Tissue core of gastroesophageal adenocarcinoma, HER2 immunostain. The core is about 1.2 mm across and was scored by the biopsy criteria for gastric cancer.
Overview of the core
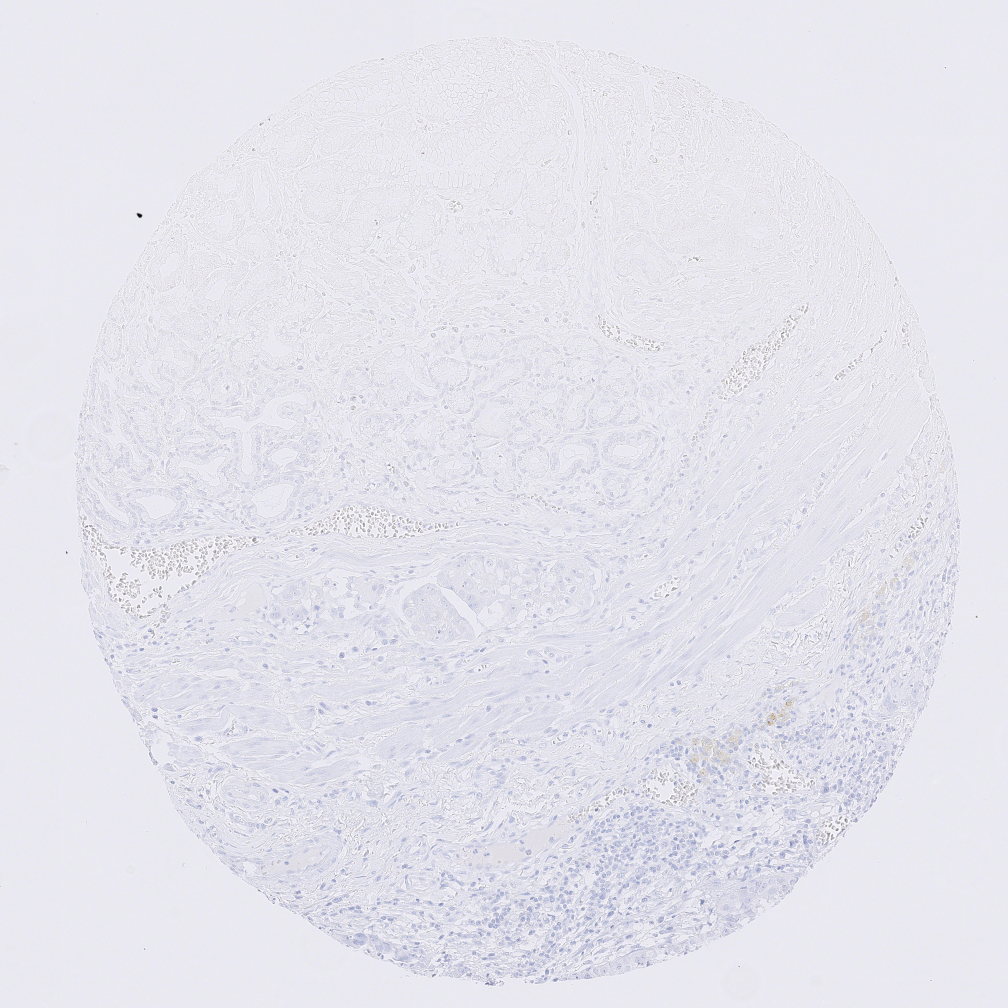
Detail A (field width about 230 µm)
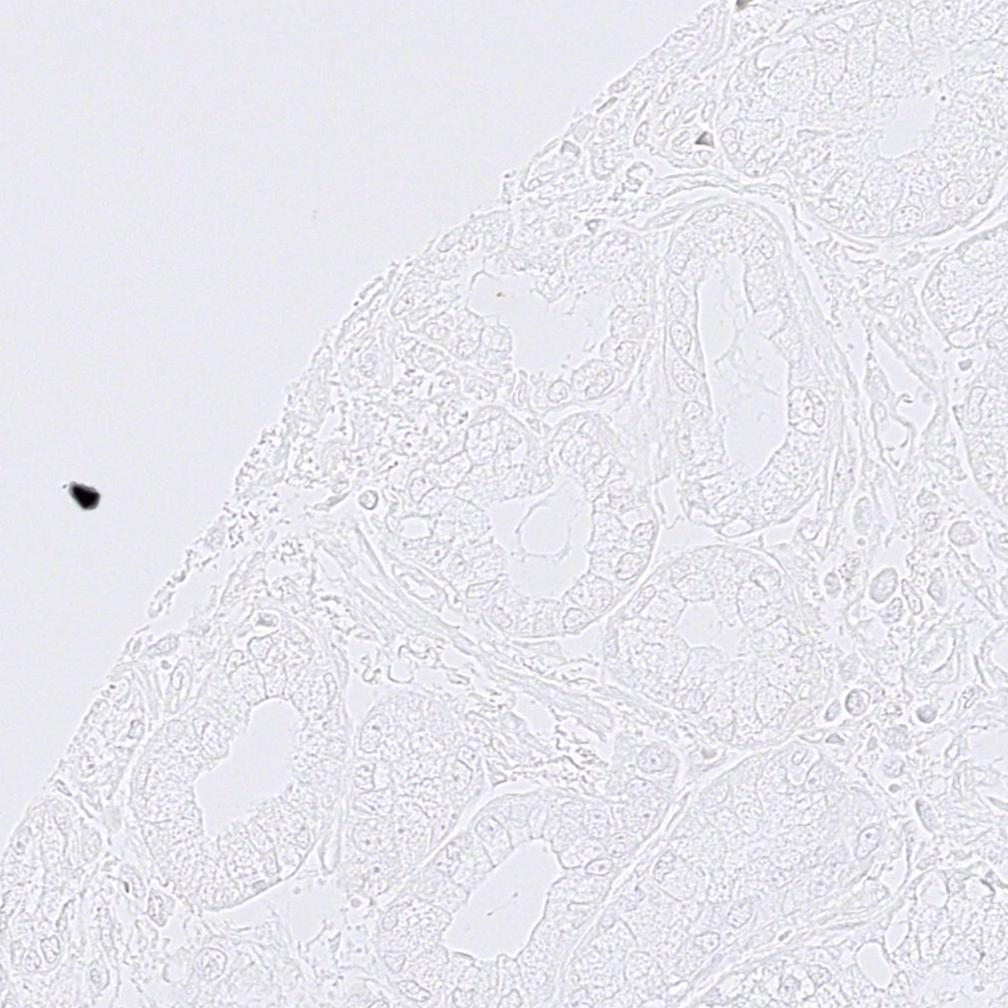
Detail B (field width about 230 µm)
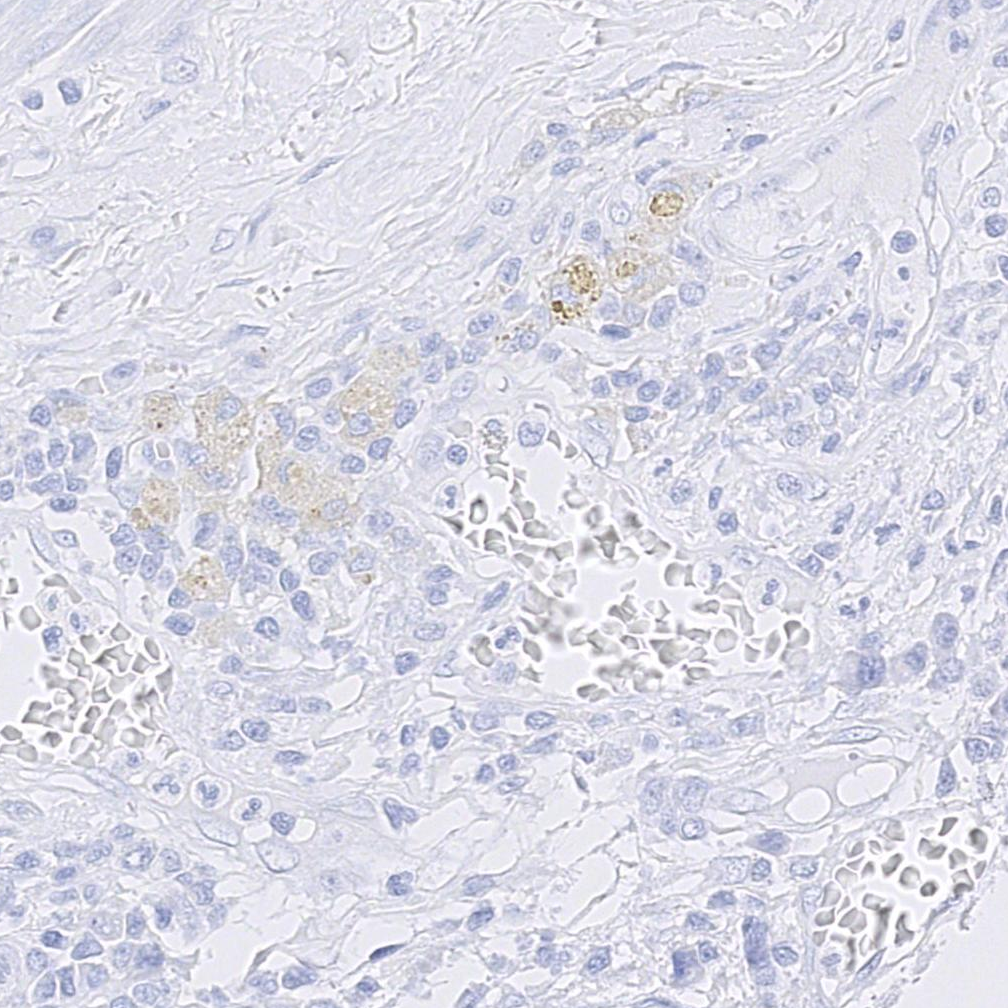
HER2 IHC score 0, defined as no membrane staining, or staining in fewer than 5 tumor cells. The result is negative.